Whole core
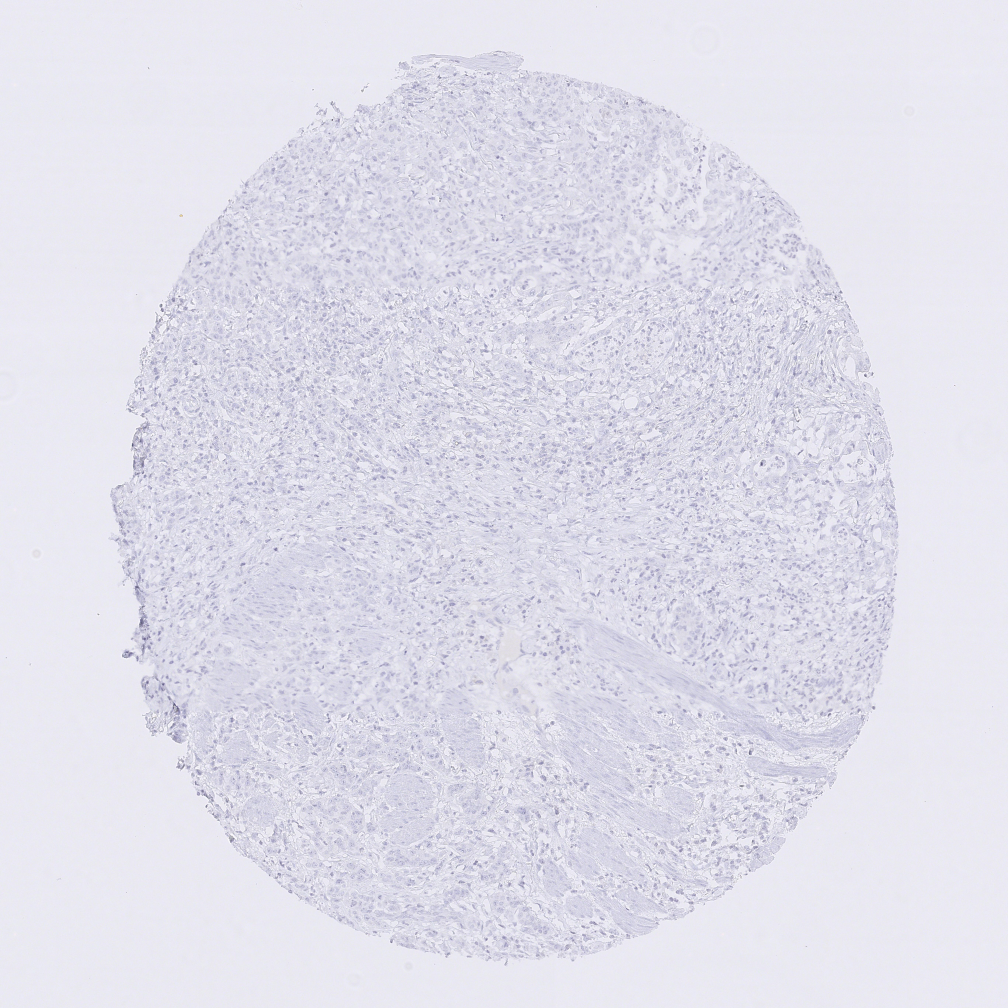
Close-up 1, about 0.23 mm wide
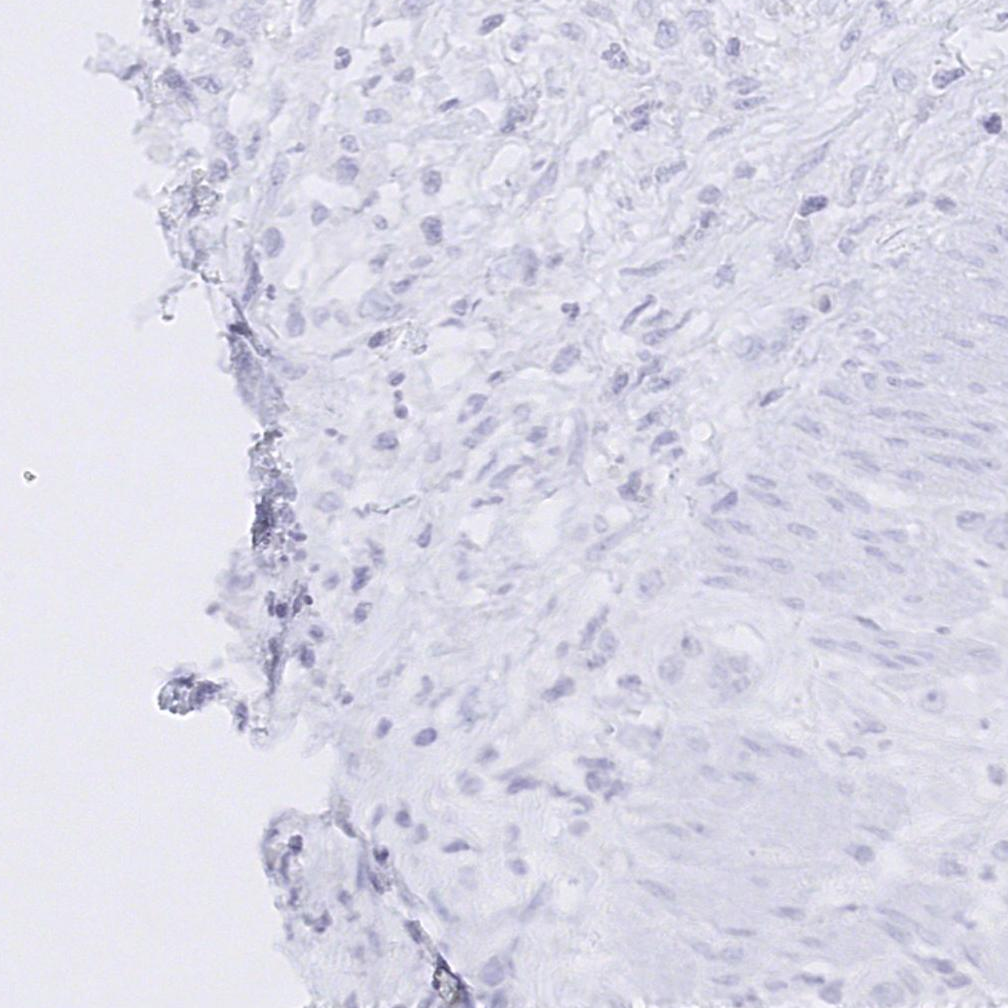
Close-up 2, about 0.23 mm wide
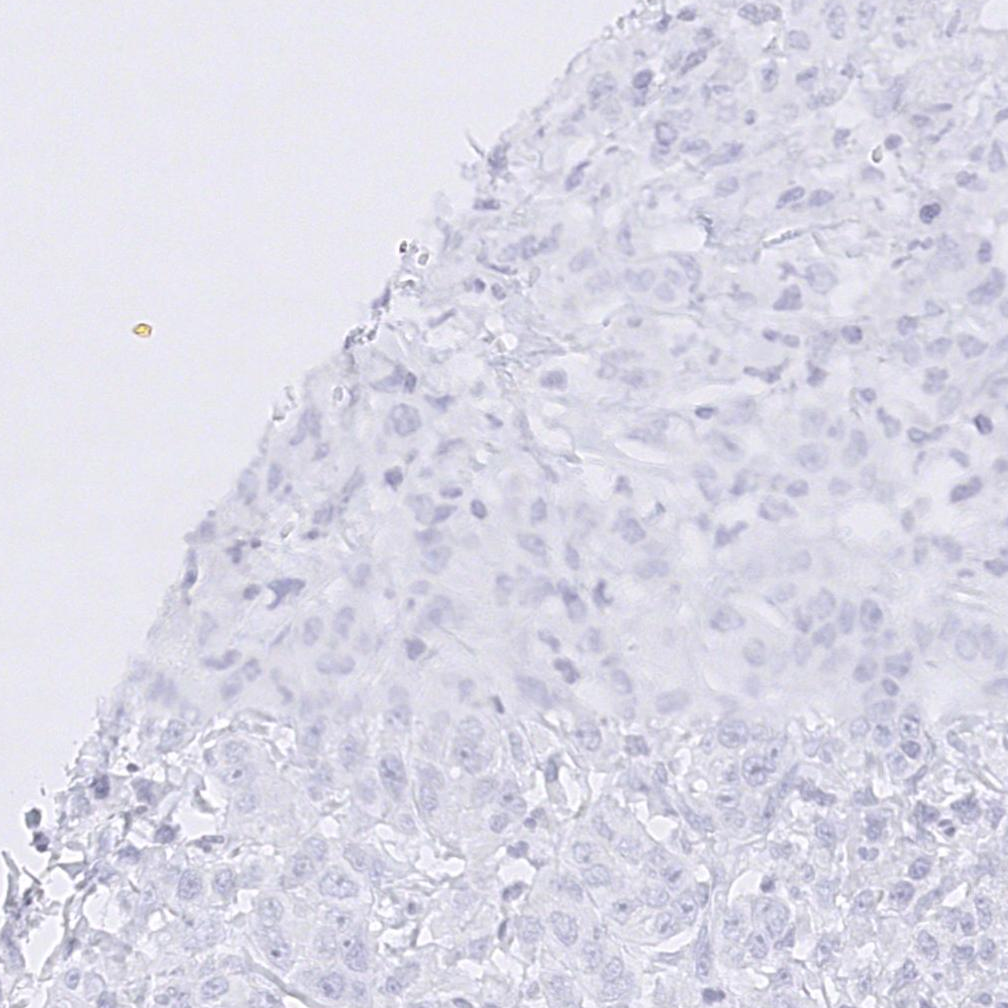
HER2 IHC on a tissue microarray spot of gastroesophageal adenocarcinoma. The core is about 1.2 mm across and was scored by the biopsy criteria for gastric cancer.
HER2 score: 0
Interpretation: negative